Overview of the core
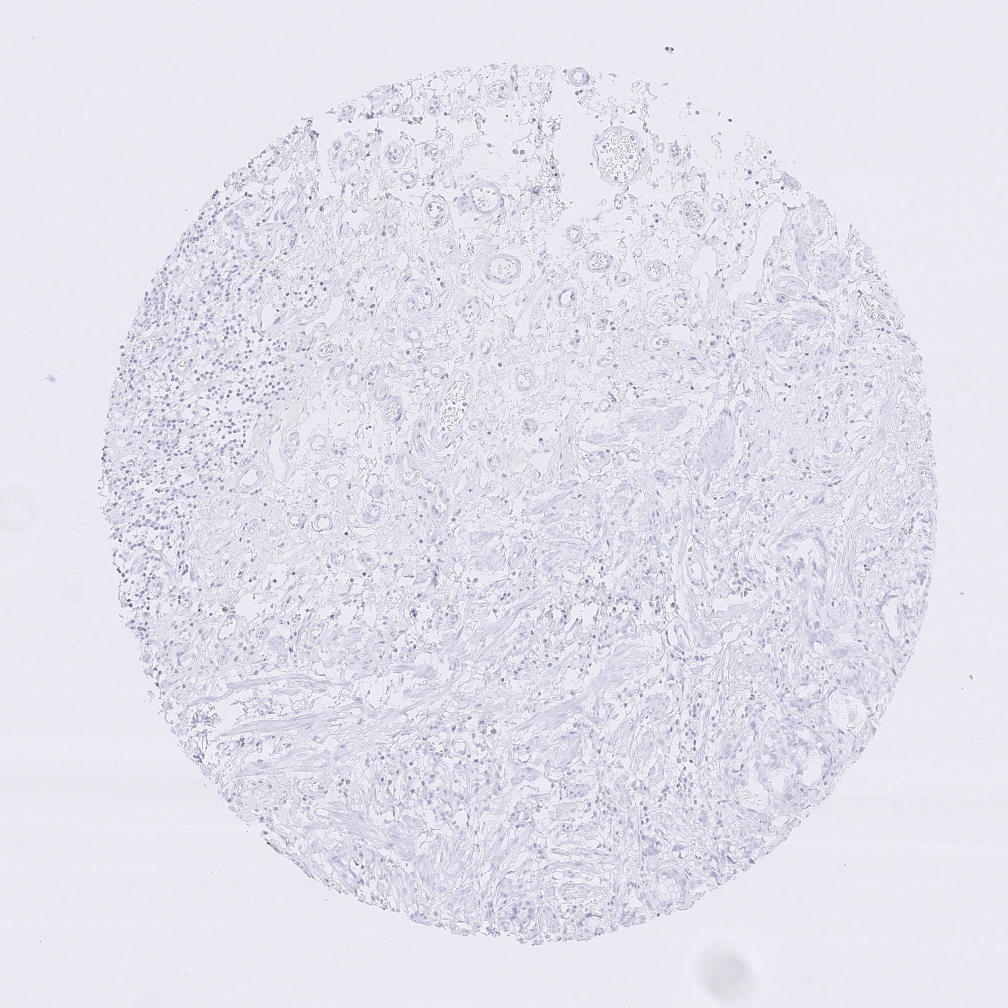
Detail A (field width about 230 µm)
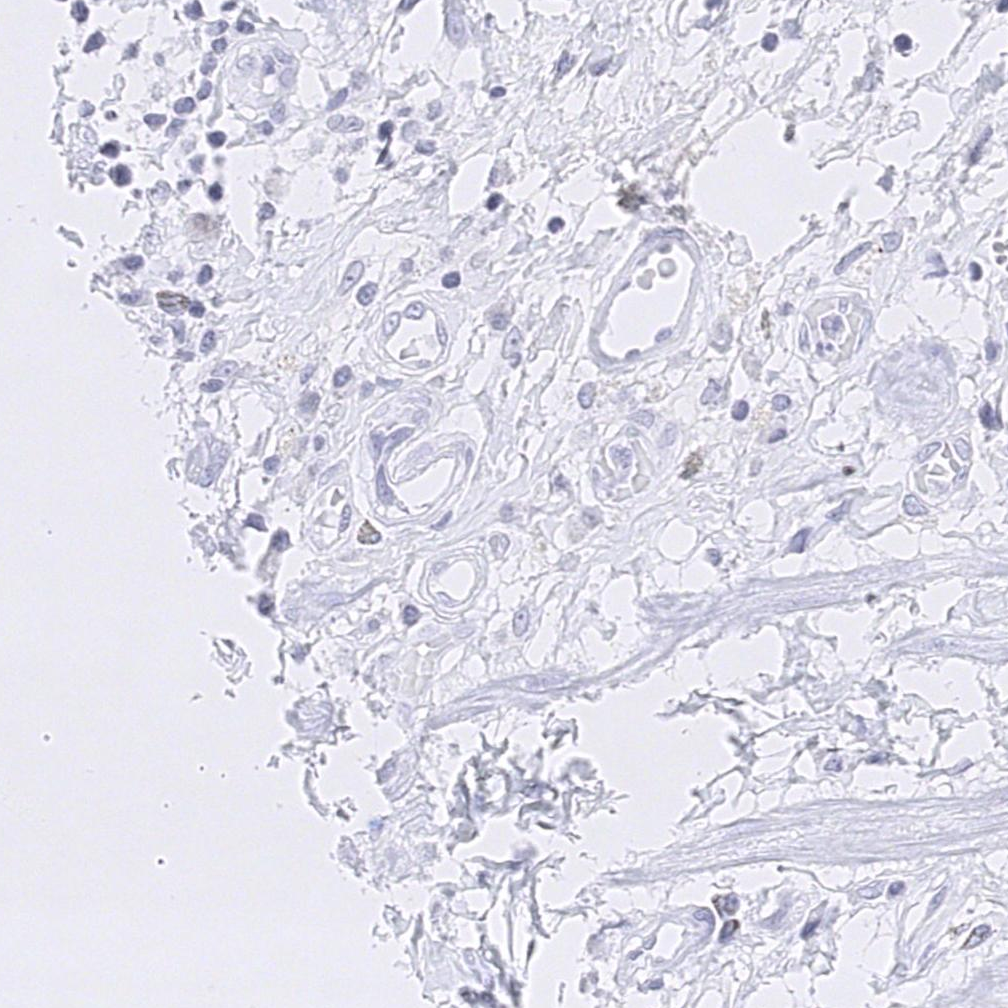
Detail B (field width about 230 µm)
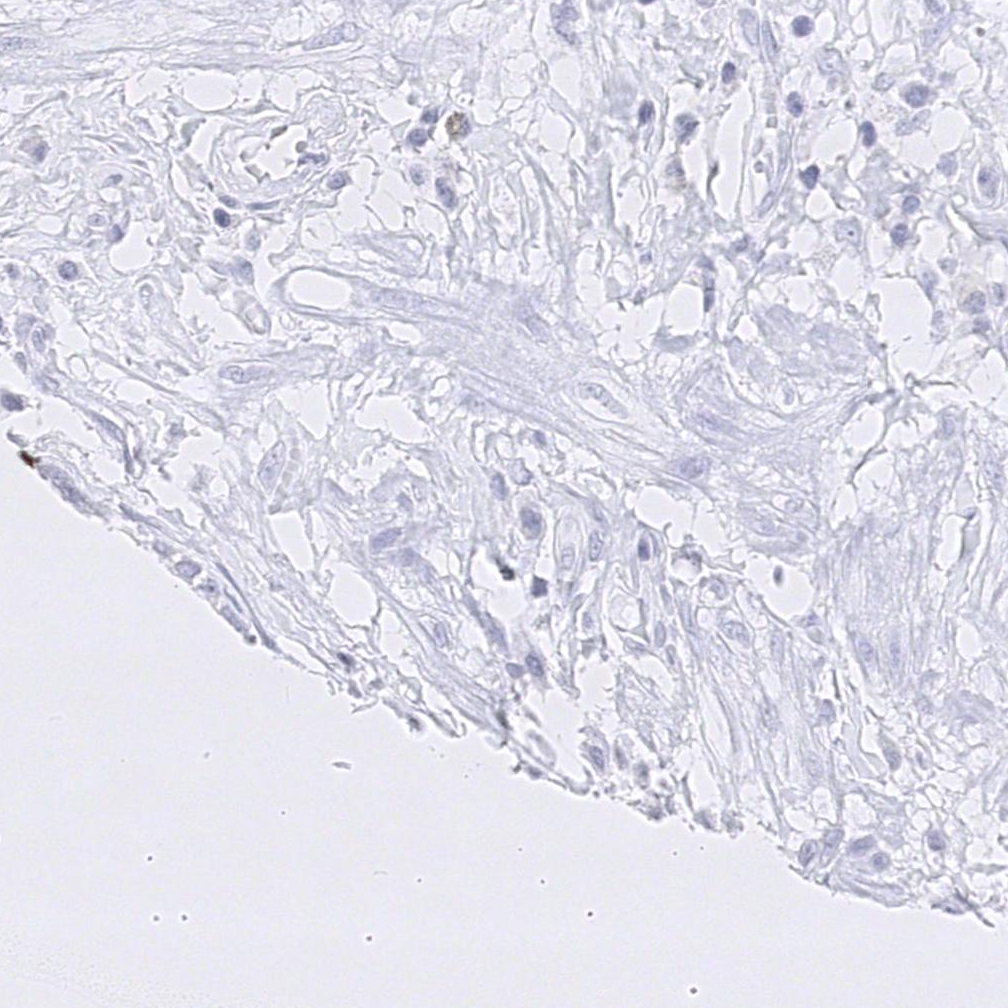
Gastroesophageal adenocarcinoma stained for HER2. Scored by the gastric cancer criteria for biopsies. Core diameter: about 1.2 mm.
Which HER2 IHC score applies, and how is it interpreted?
HER2 score: 0 (negative).